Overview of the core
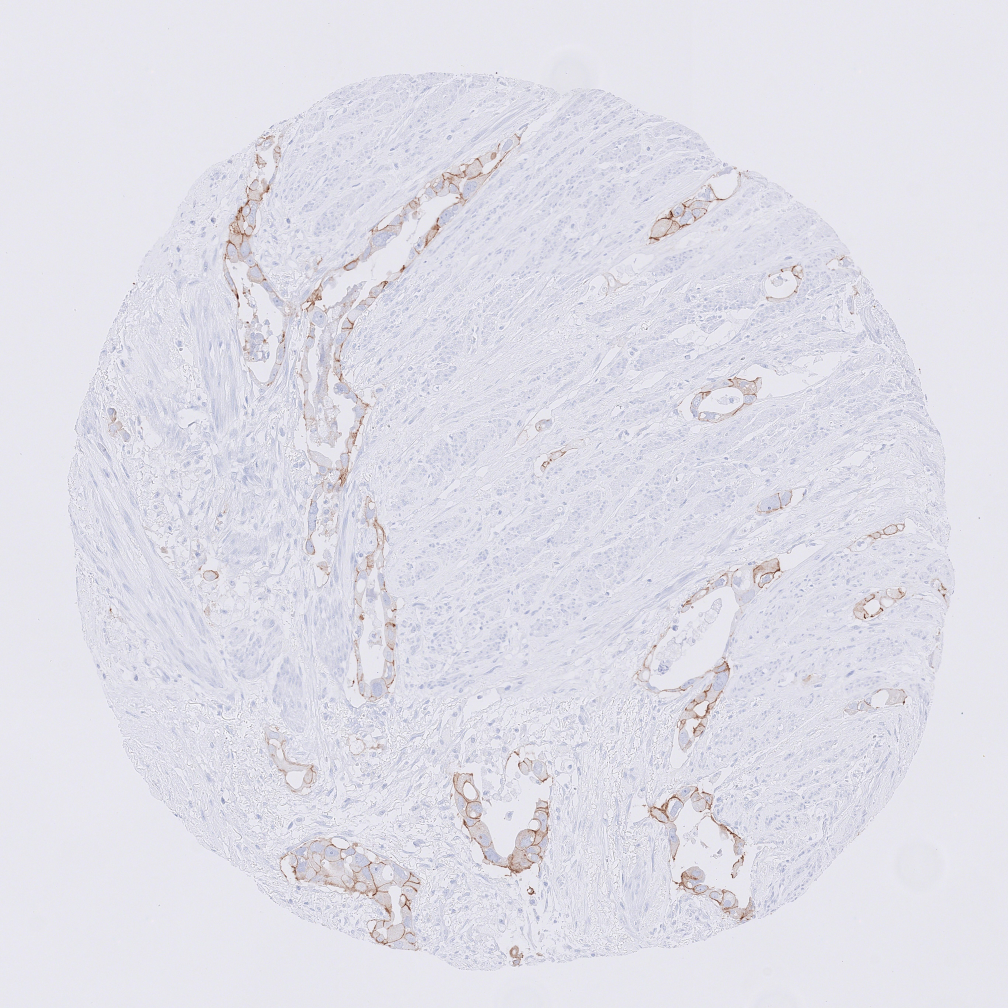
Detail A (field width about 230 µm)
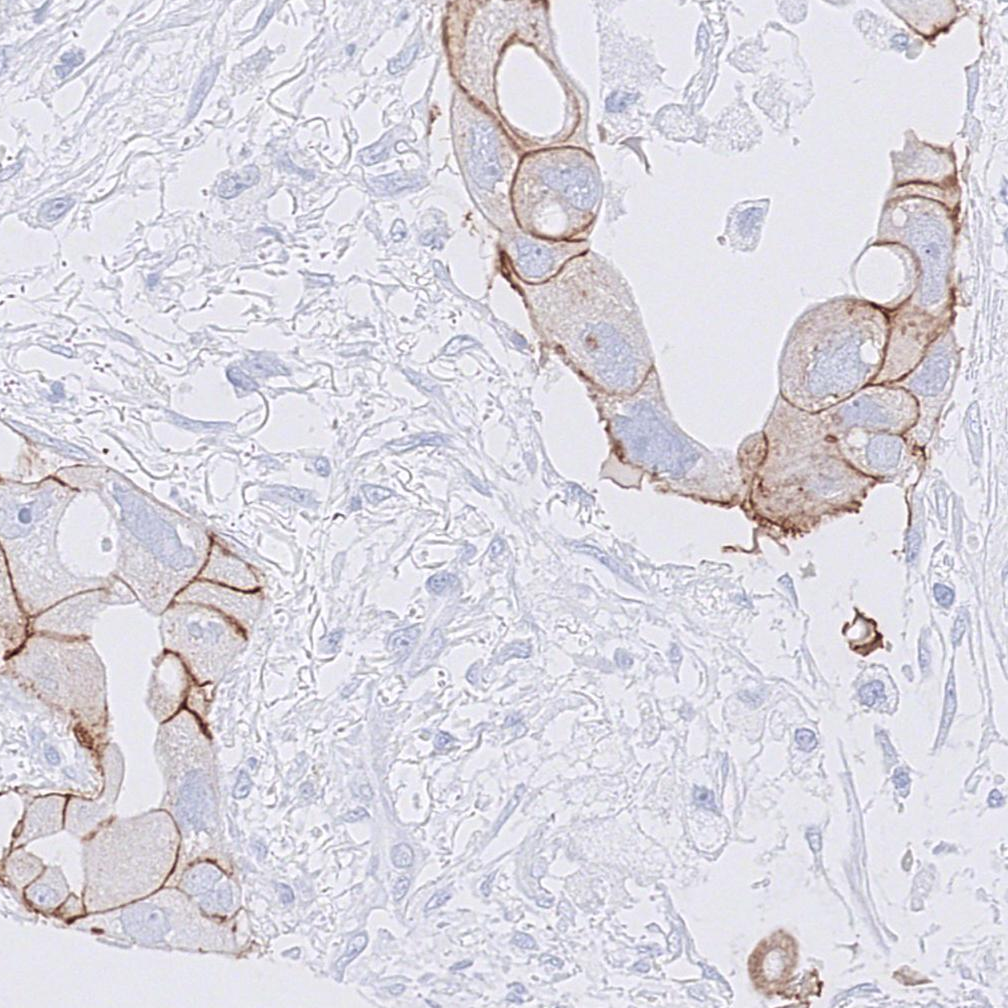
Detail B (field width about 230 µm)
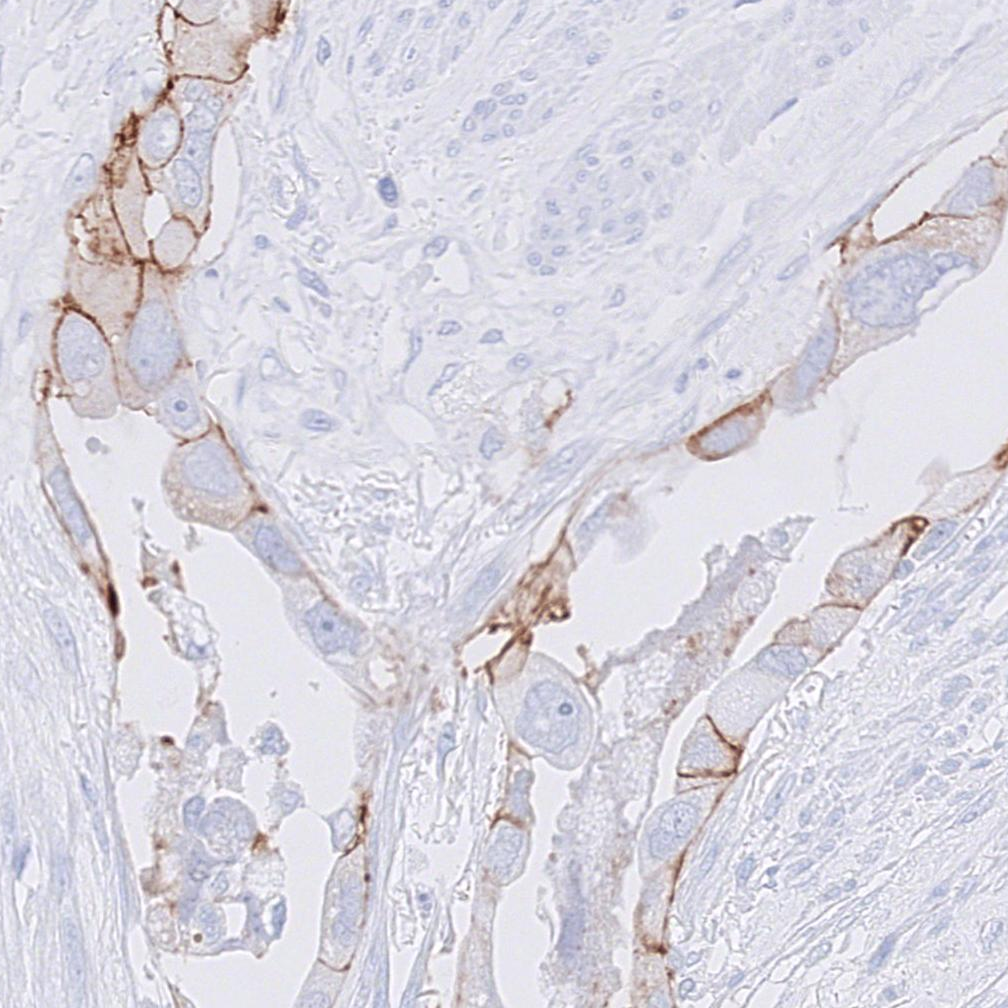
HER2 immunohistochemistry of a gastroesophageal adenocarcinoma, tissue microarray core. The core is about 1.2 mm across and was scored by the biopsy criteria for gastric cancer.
IHC score: 3+ (positive).